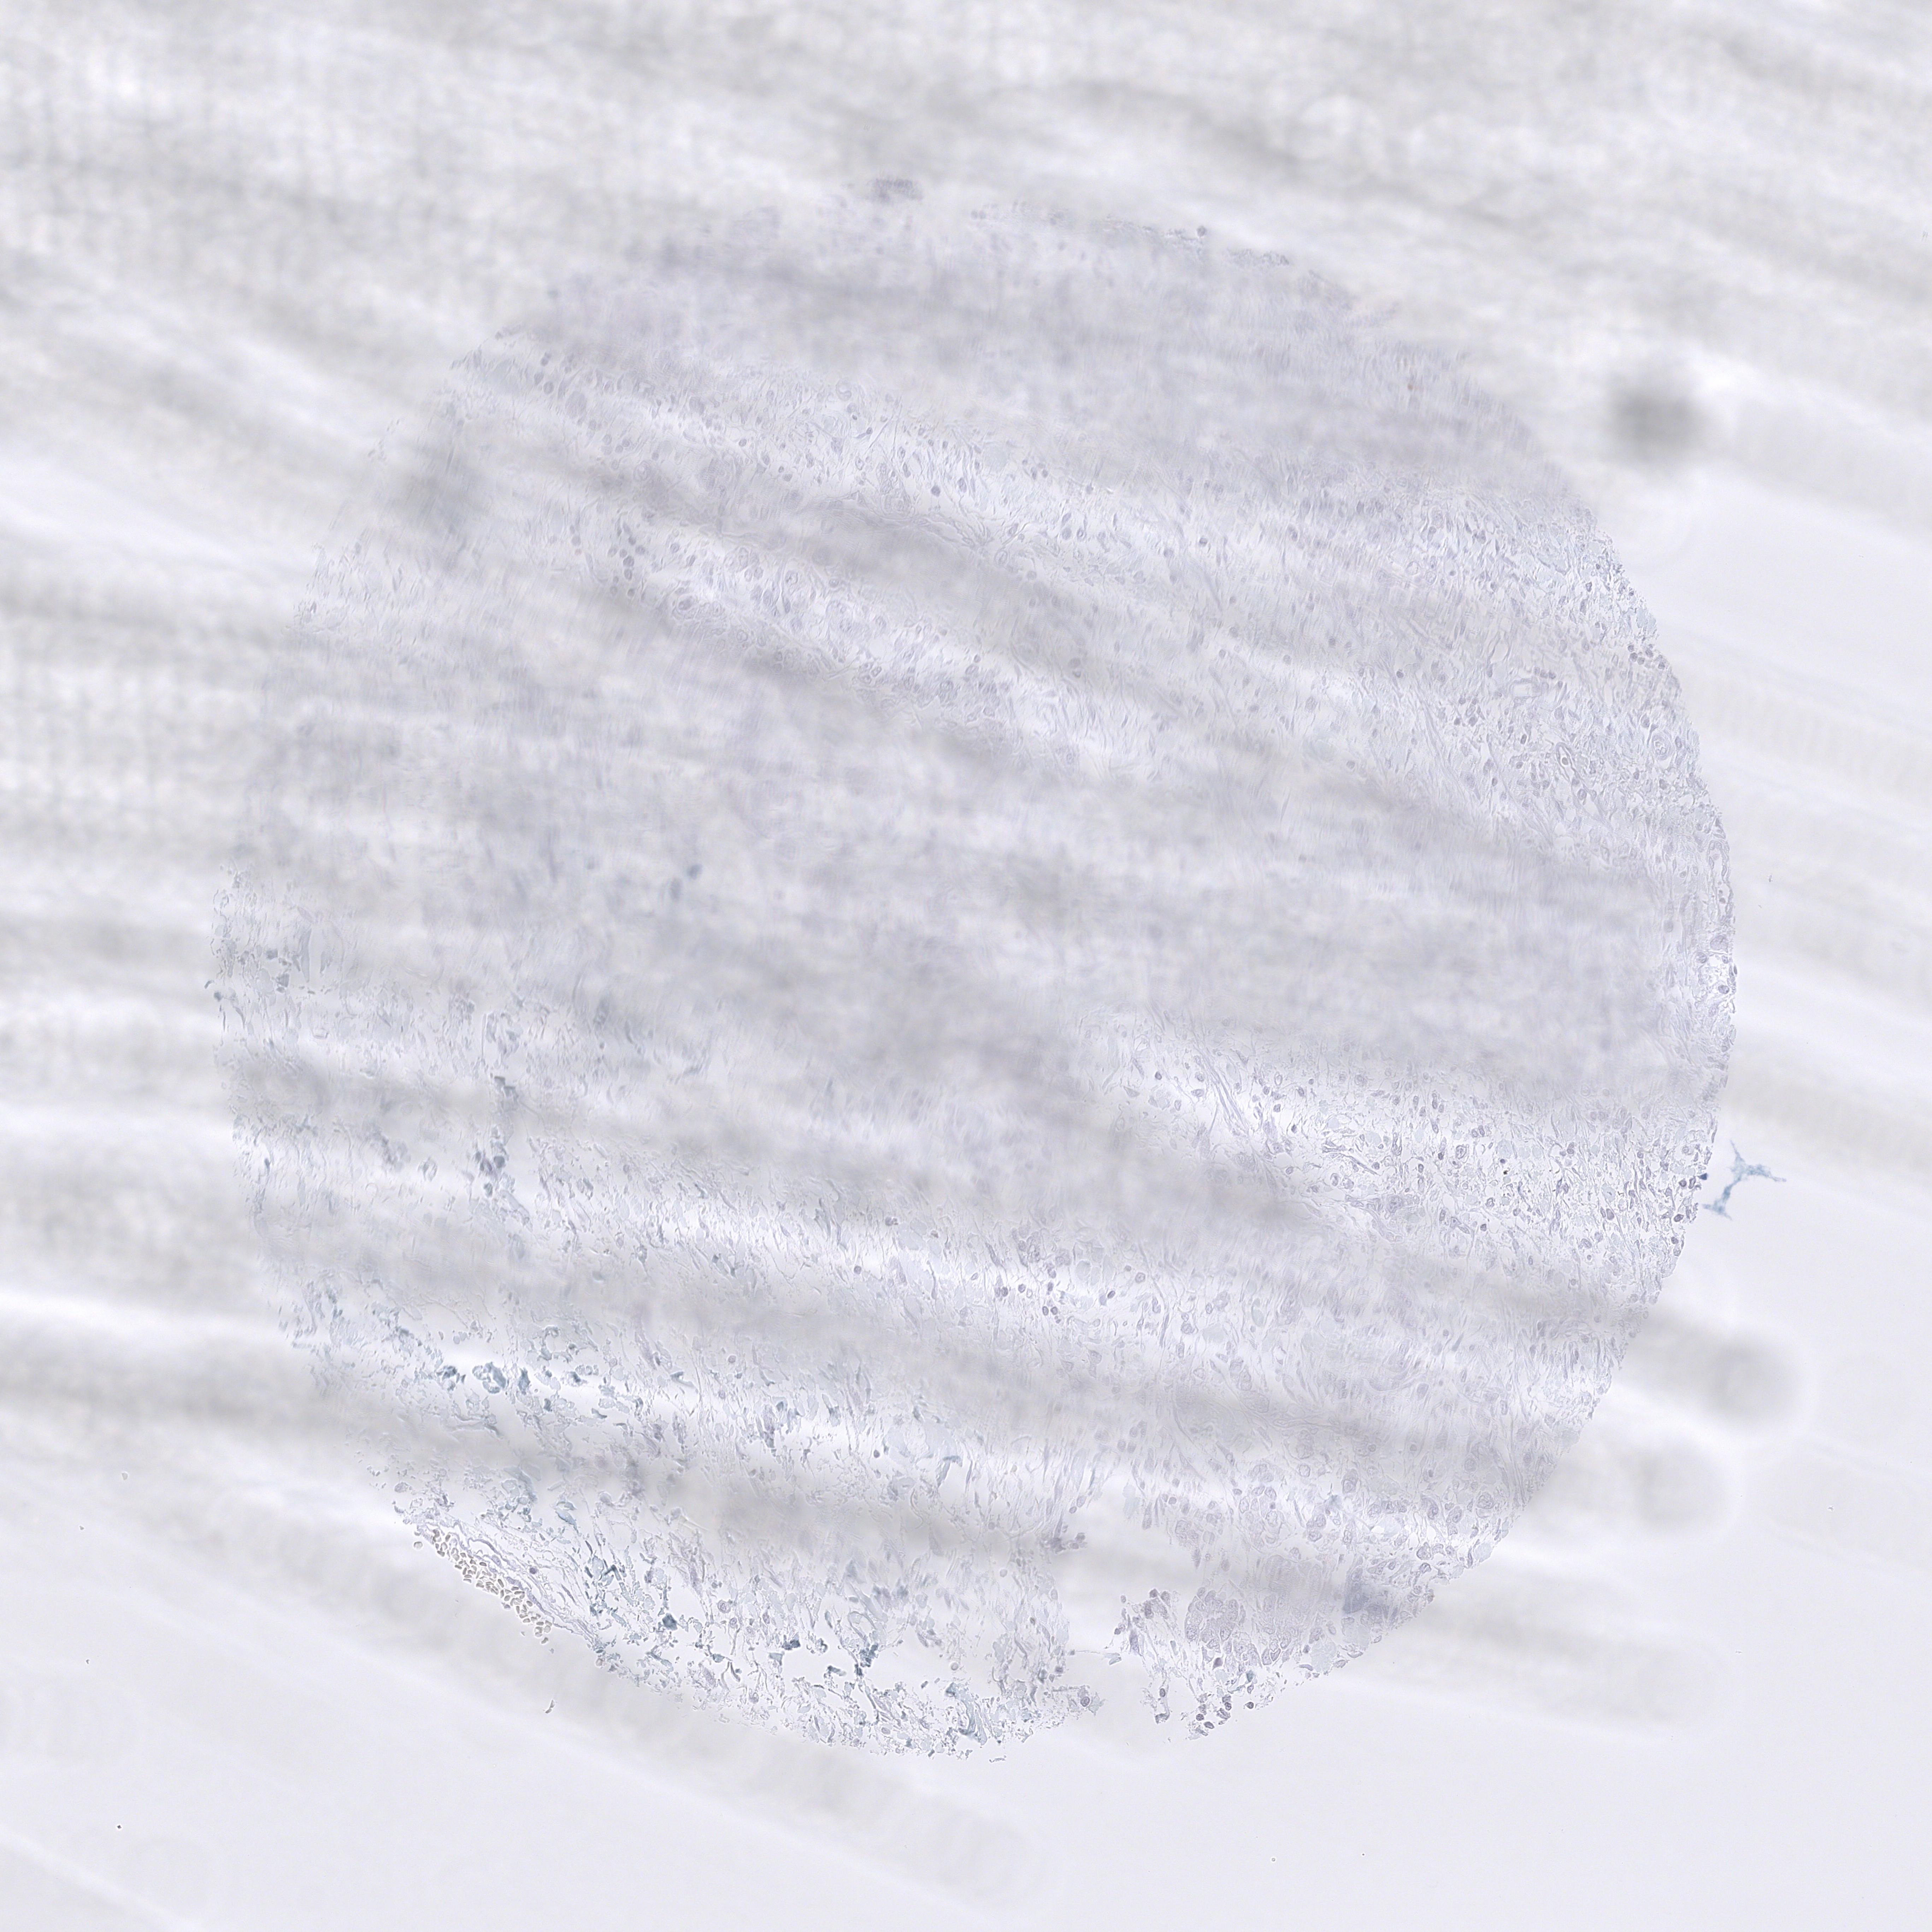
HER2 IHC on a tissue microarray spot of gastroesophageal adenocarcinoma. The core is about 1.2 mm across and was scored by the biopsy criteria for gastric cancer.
{"her2_score": "0", "interpretation": "negative"}